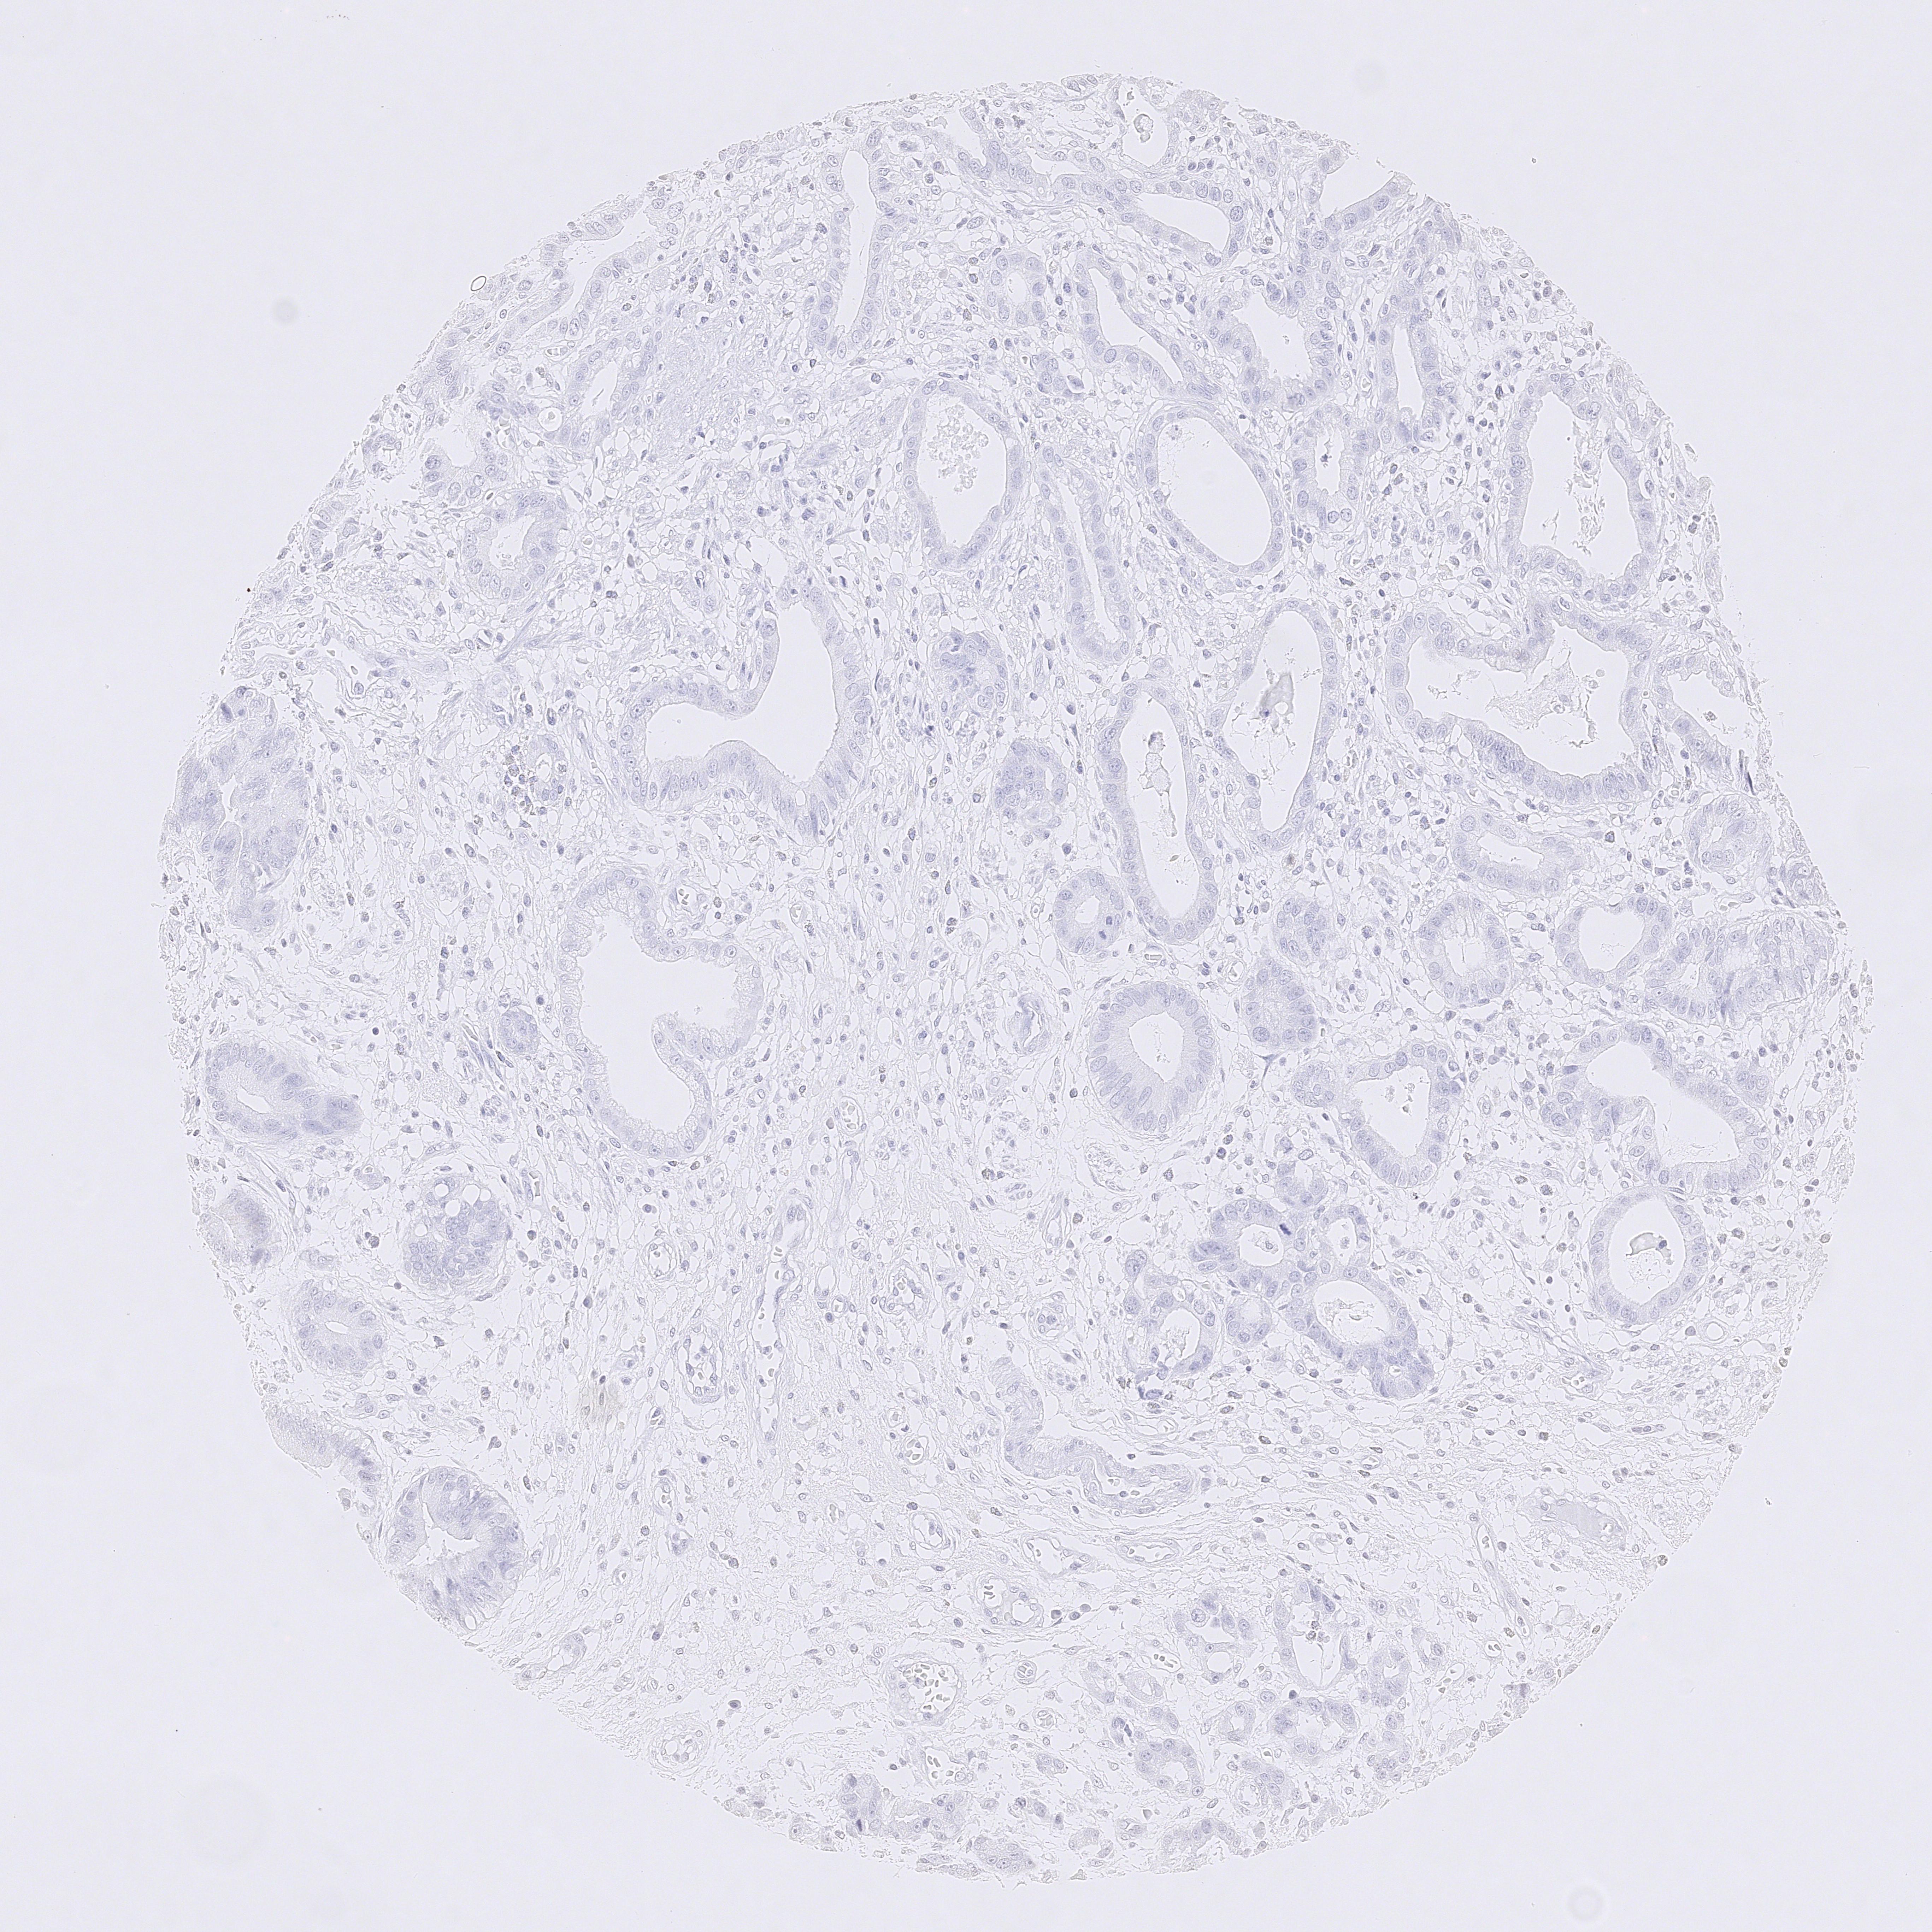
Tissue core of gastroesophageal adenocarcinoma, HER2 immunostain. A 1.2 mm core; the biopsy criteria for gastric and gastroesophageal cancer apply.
HER2 score 0, defined as no group of 5 or more tumor cells with membrane staining. The result is negative.